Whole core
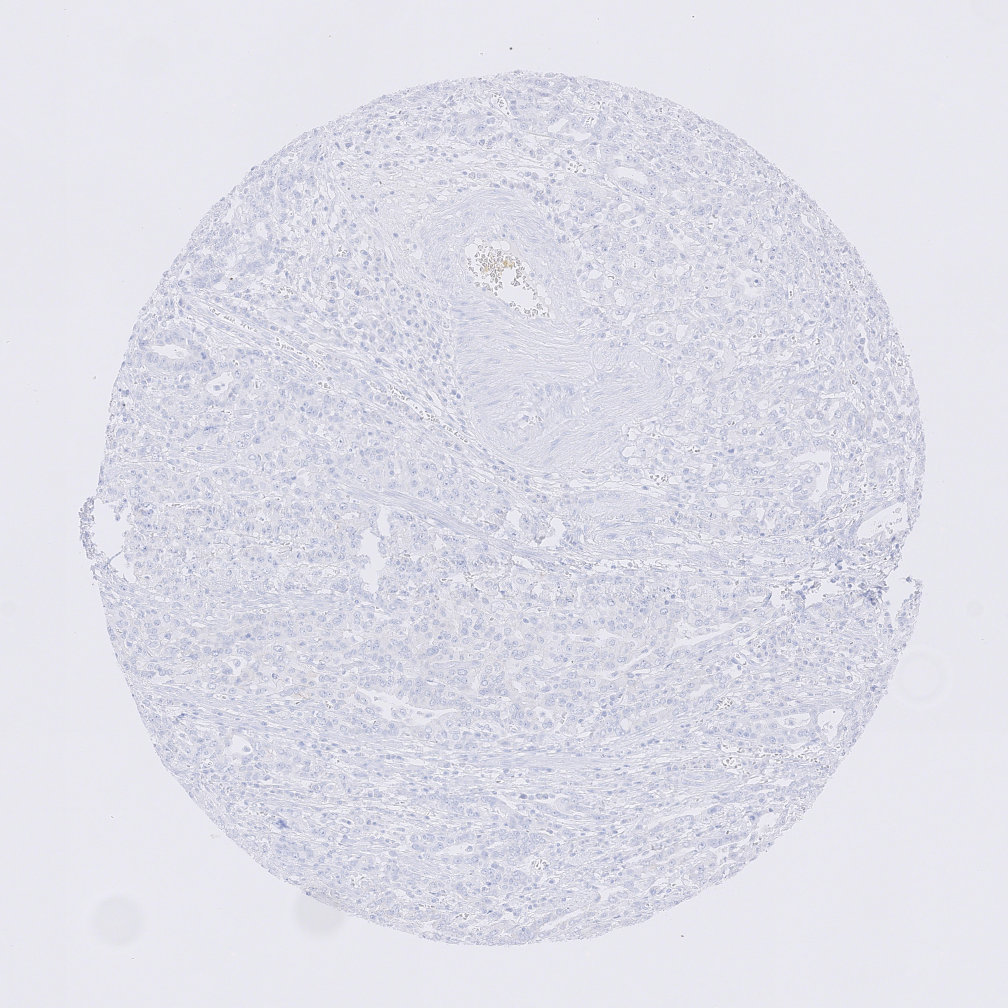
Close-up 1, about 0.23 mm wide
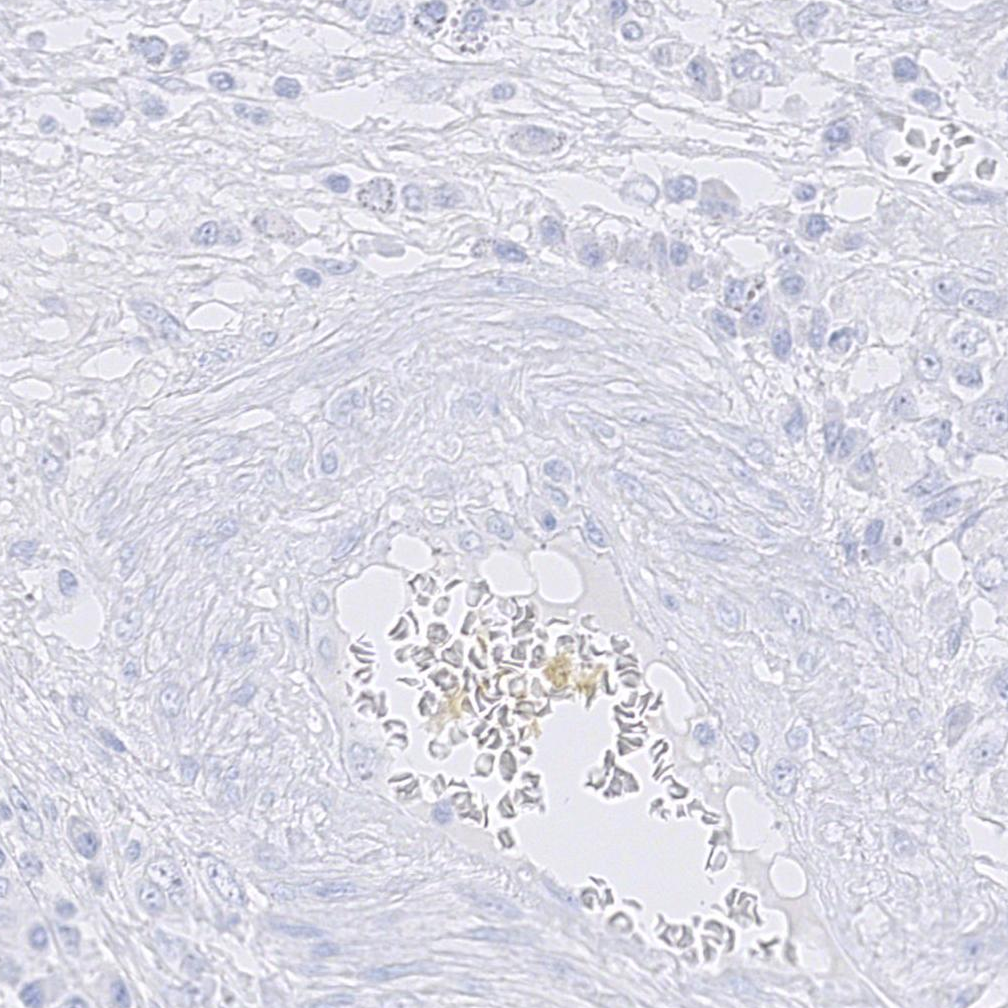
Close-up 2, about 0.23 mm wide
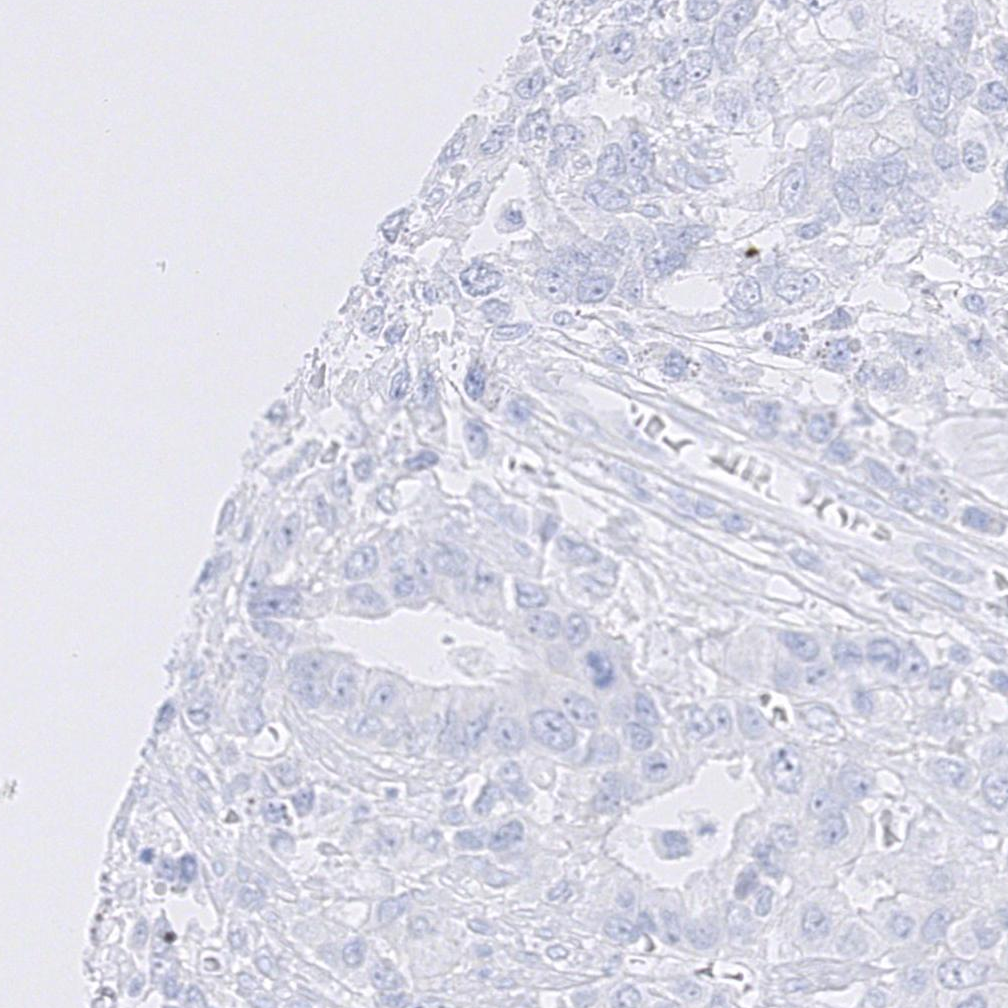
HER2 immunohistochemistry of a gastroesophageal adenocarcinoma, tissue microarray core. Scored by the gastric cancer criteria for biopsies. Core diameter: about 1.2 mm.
HER2 IHC score: 0, negative. This score means no membrane staining, or staining in fewer than 5 tumor cells.